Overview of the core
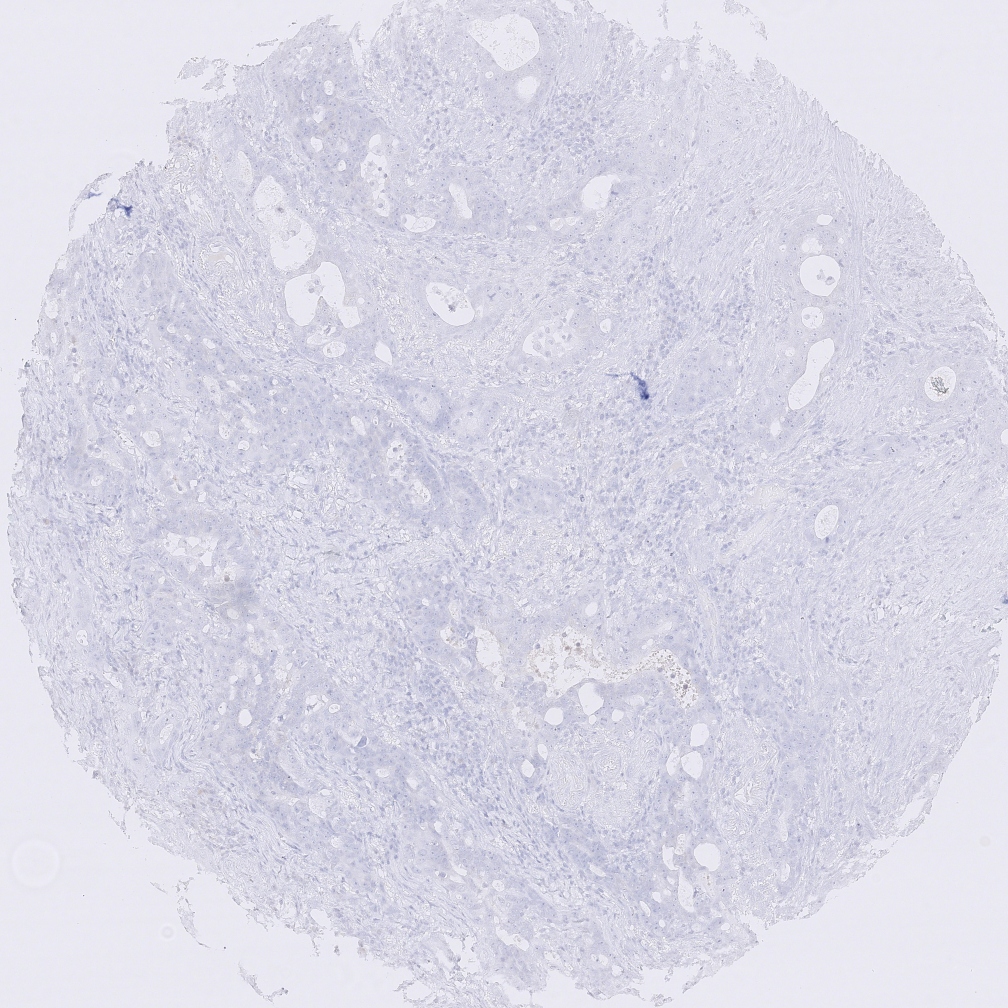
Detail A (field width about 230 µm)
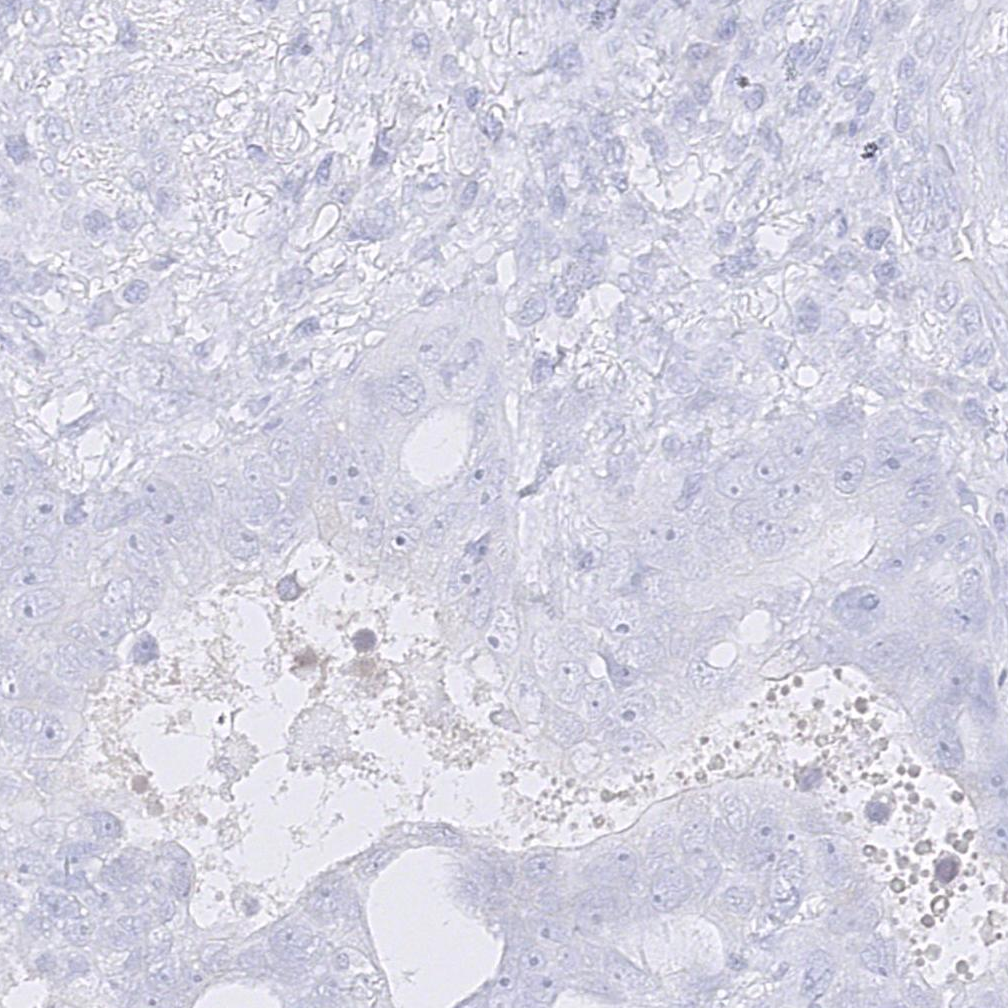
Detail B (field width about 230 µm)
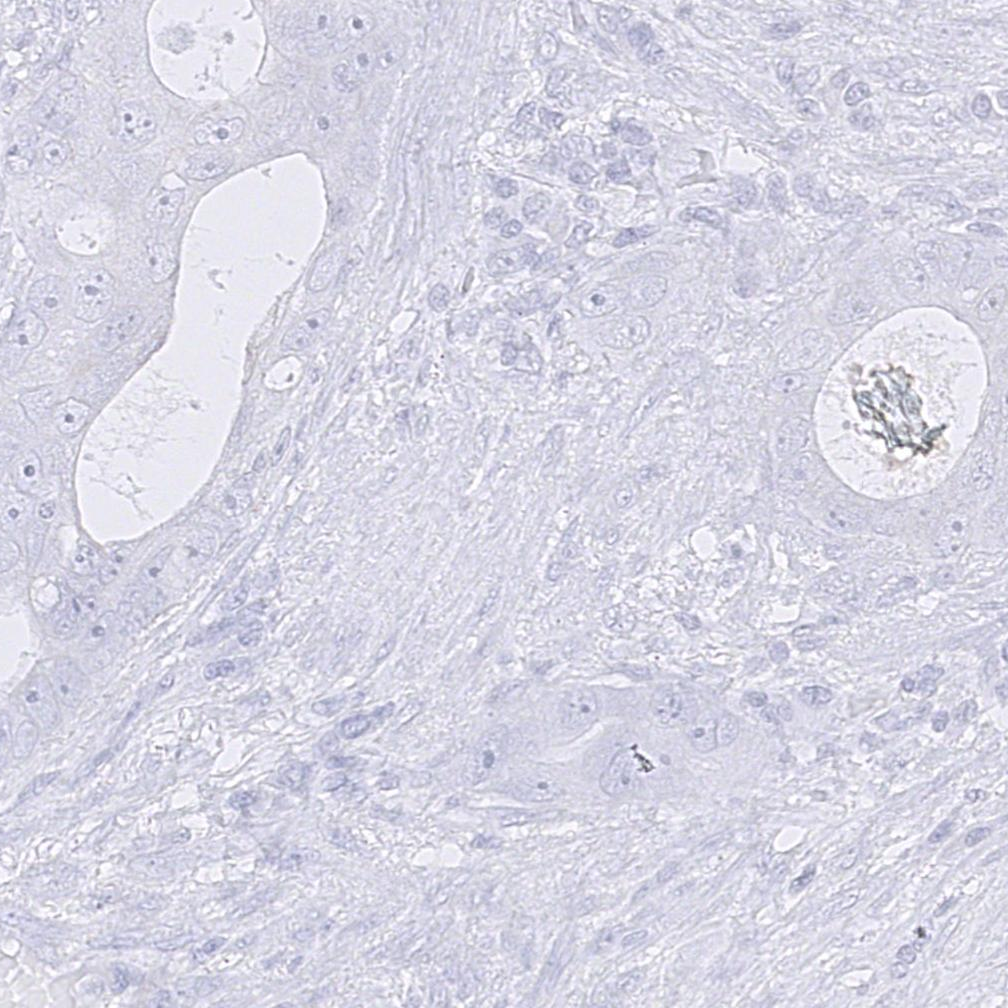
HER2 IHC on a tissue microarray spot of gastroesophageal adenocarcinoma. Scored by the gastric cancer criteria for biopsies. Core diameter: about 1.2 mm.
Negative for HER2 by immunohistochemistry (score 0).